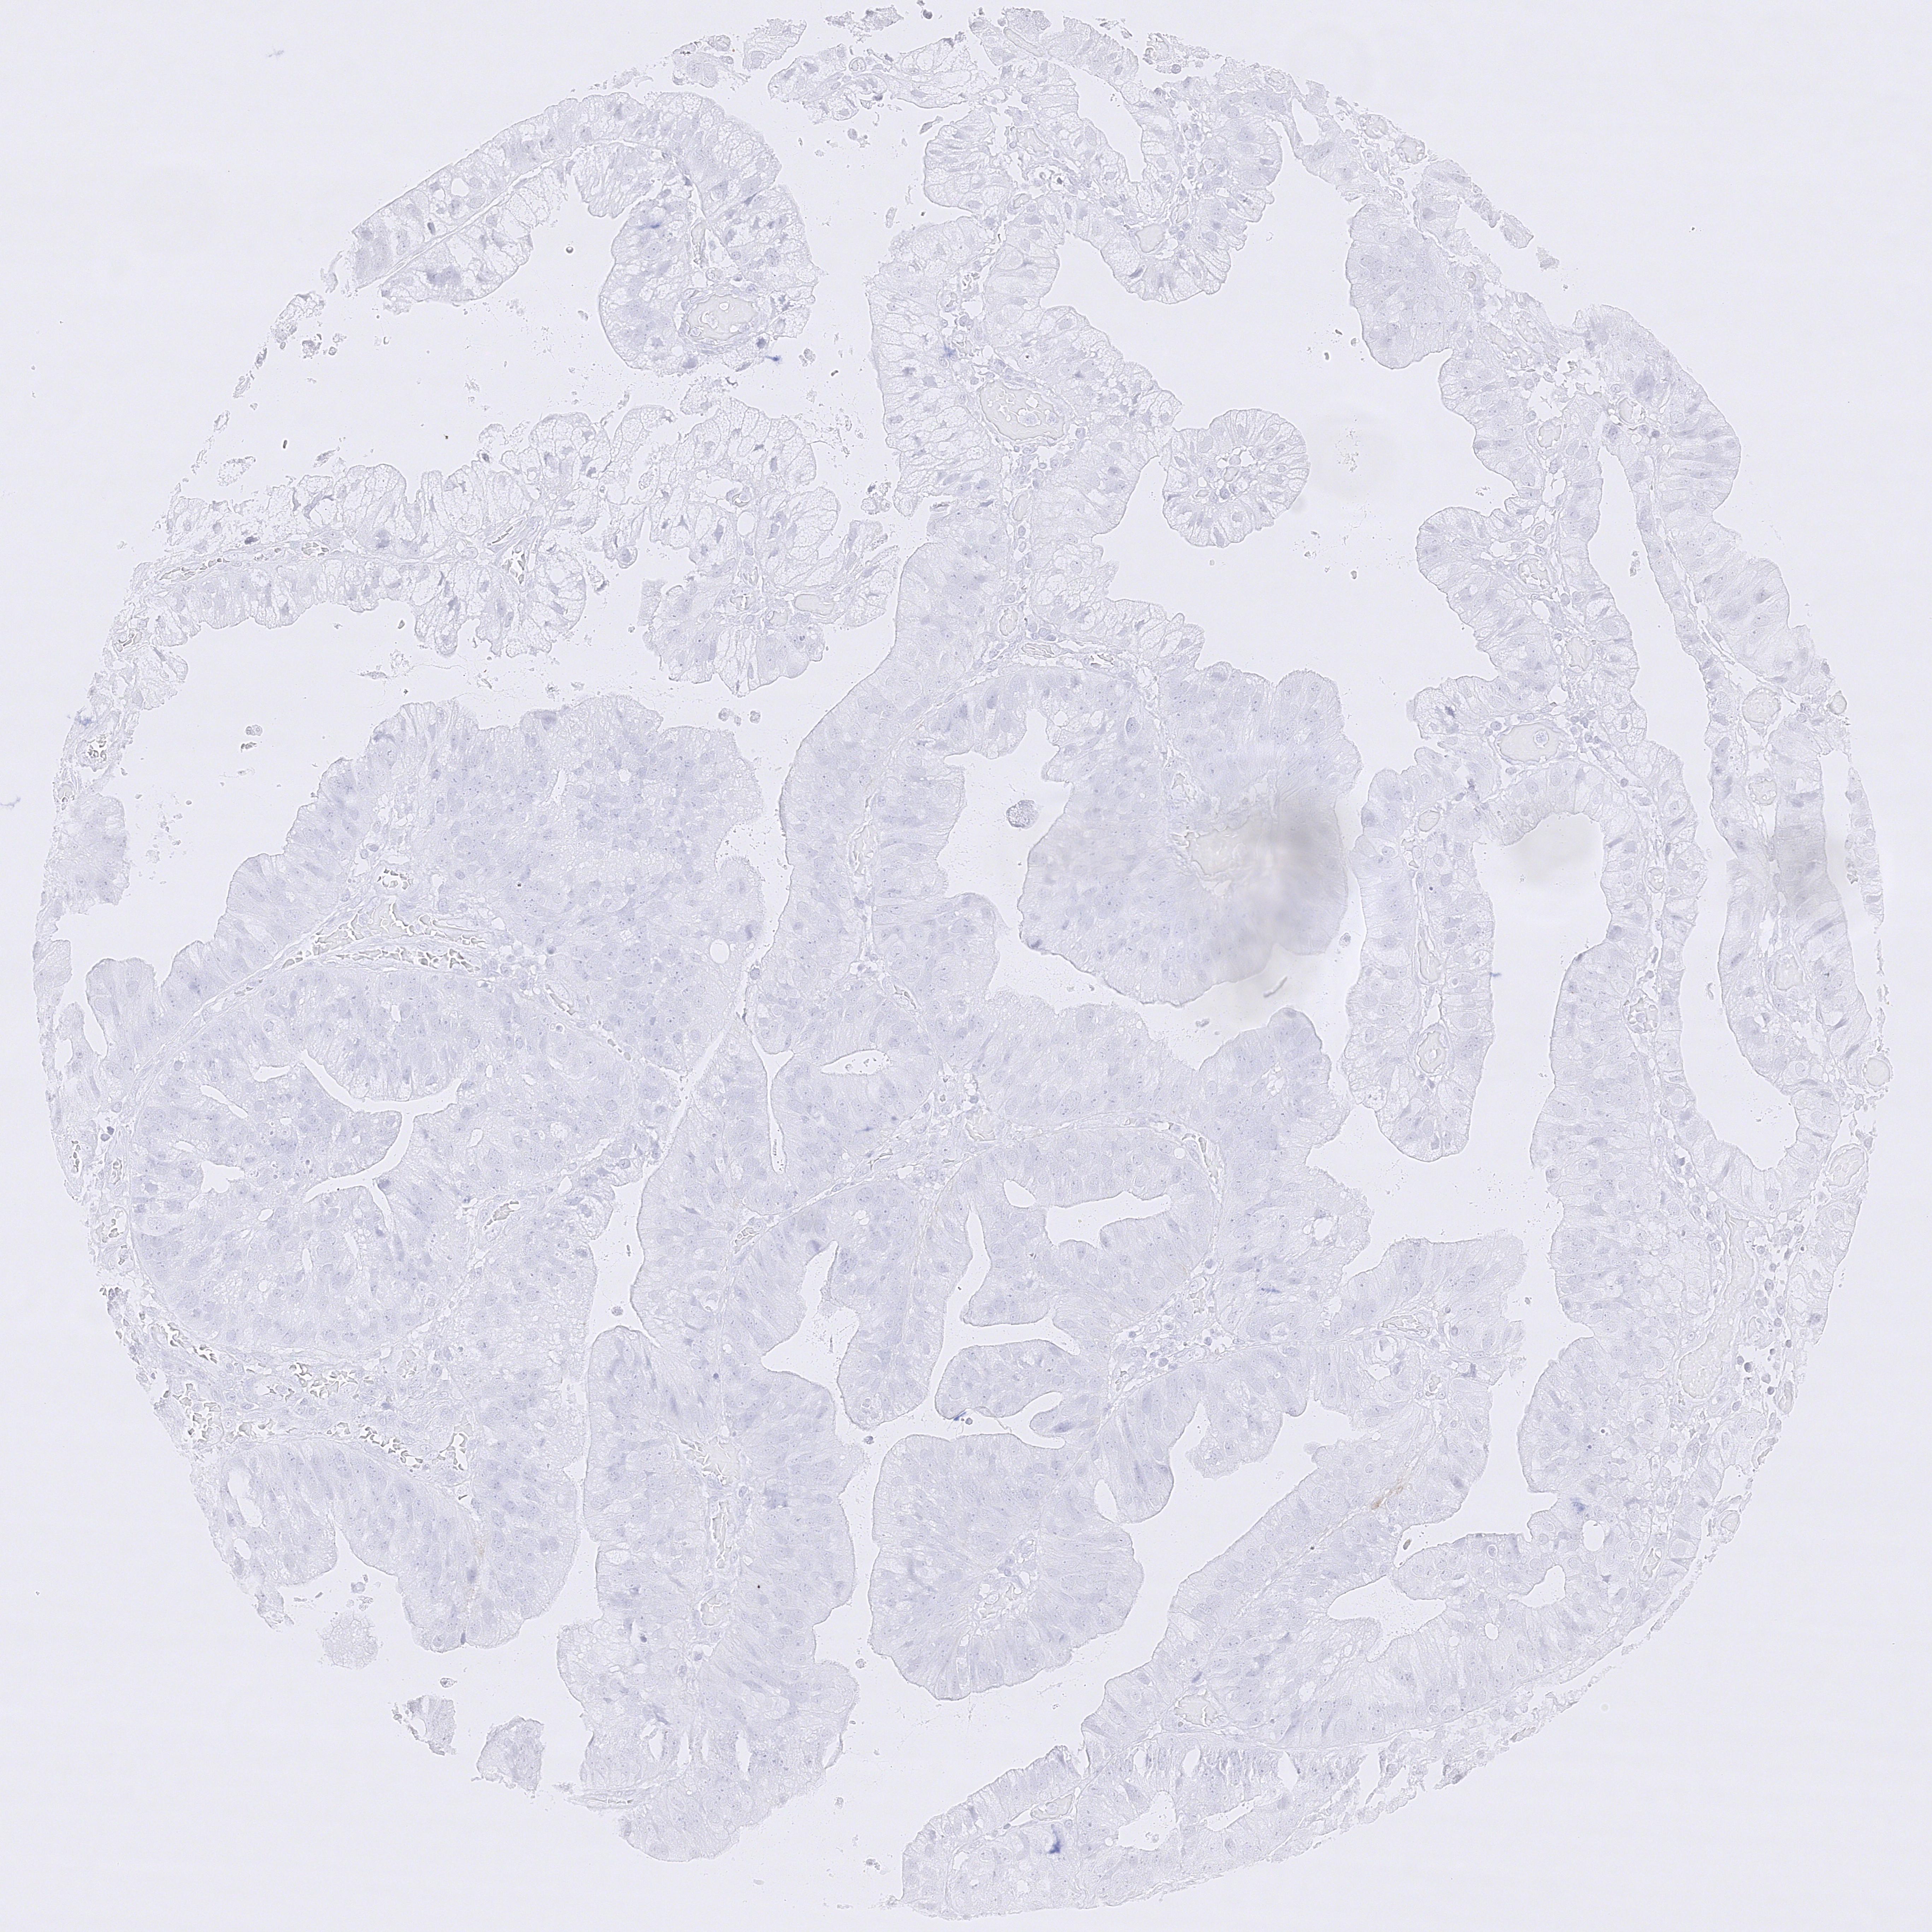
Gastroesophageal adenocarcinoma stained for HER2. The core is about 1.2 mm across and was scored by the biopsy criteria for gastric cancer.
HER2 score 0, defined as no group of 5 or more tumor cells with membrane staining. The result is negative.